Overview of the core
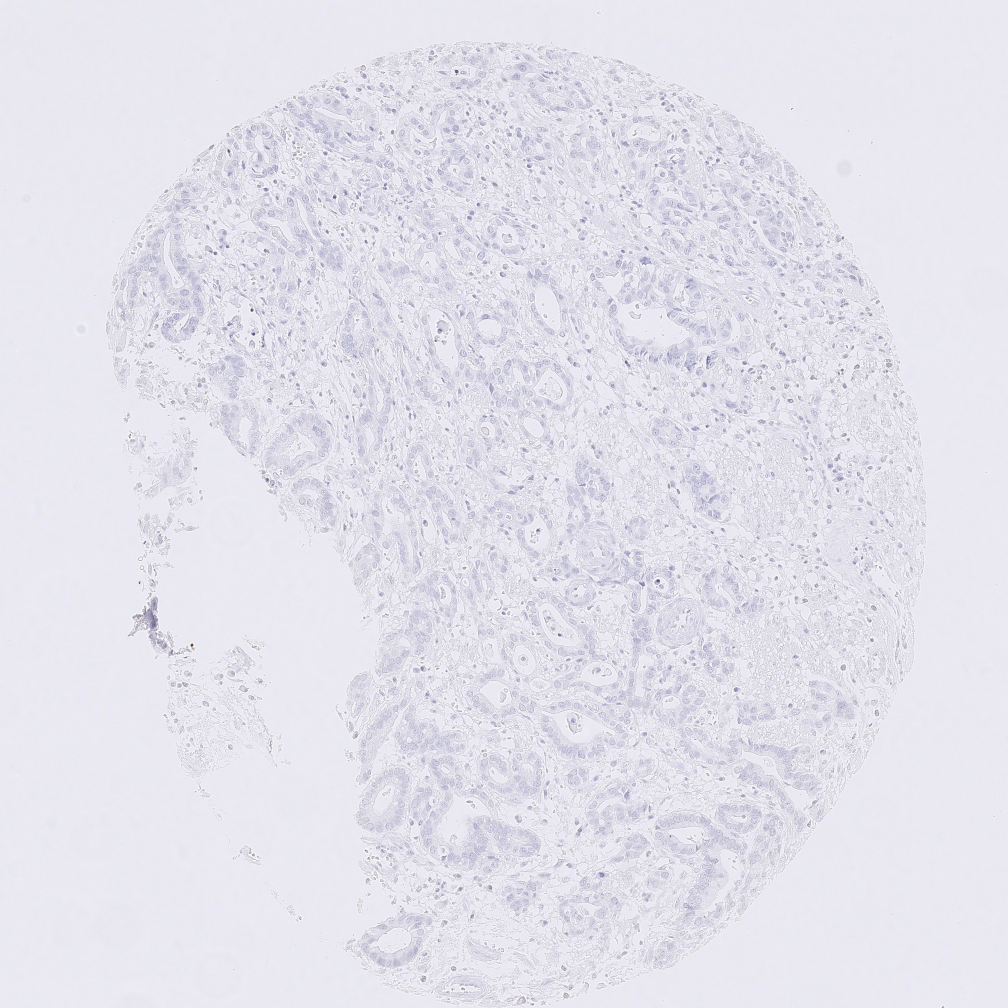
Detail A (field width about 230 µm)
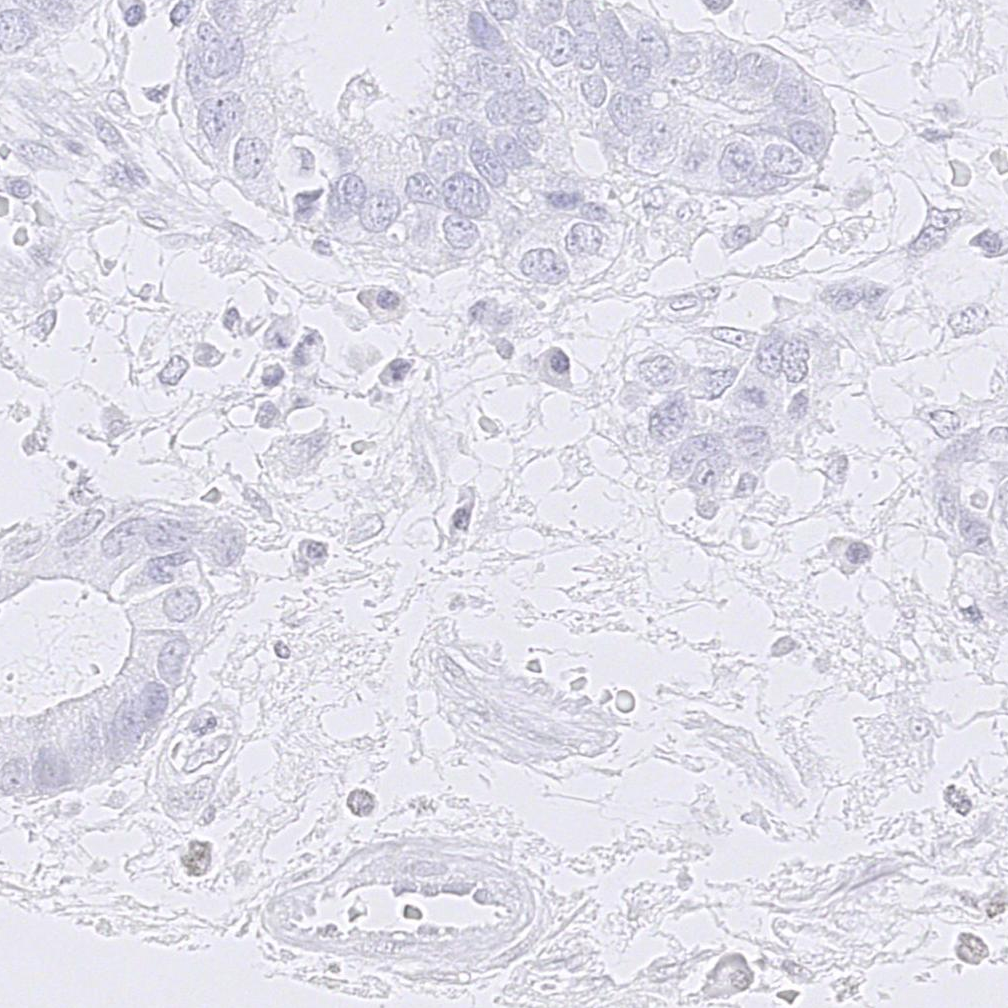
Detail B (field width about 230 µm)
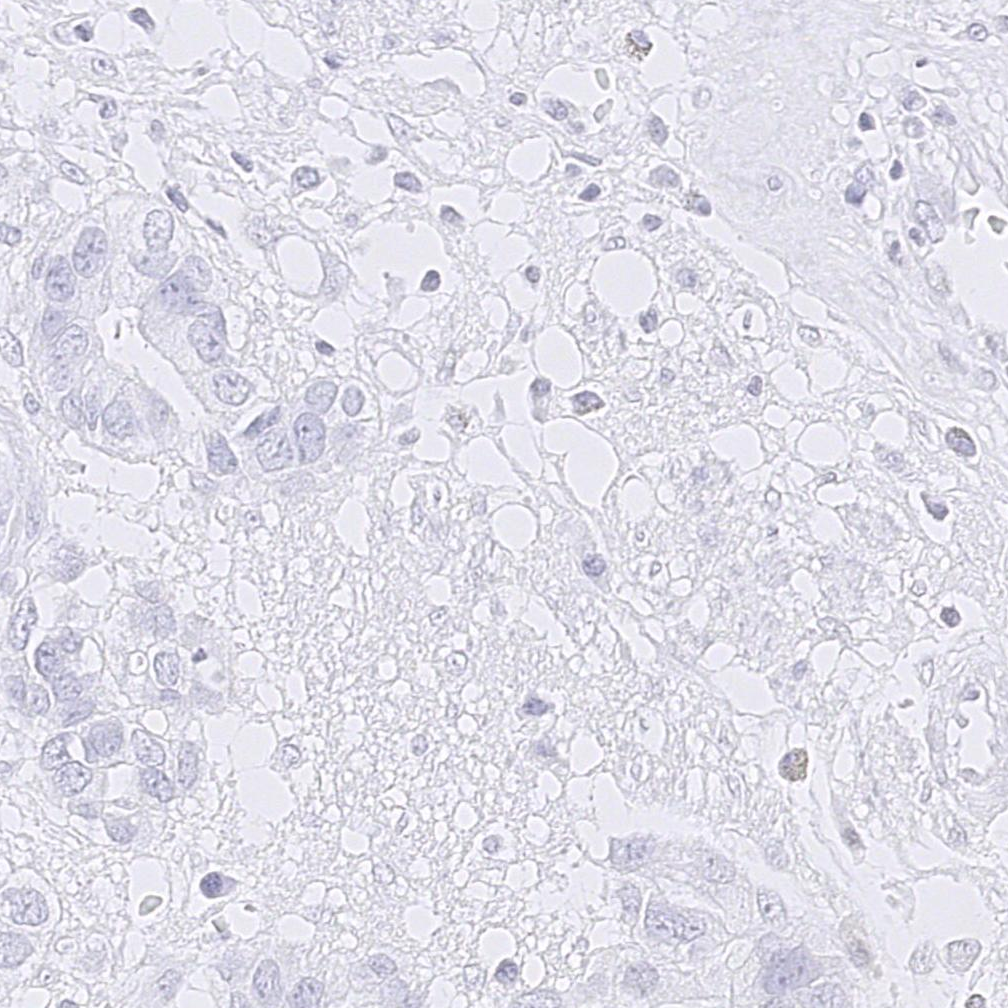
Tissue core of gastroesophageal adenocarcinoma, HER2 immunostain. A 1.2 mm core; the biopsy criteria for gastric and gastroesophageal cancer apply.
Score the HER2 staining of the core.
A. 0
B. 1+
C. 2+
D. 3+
A. 0